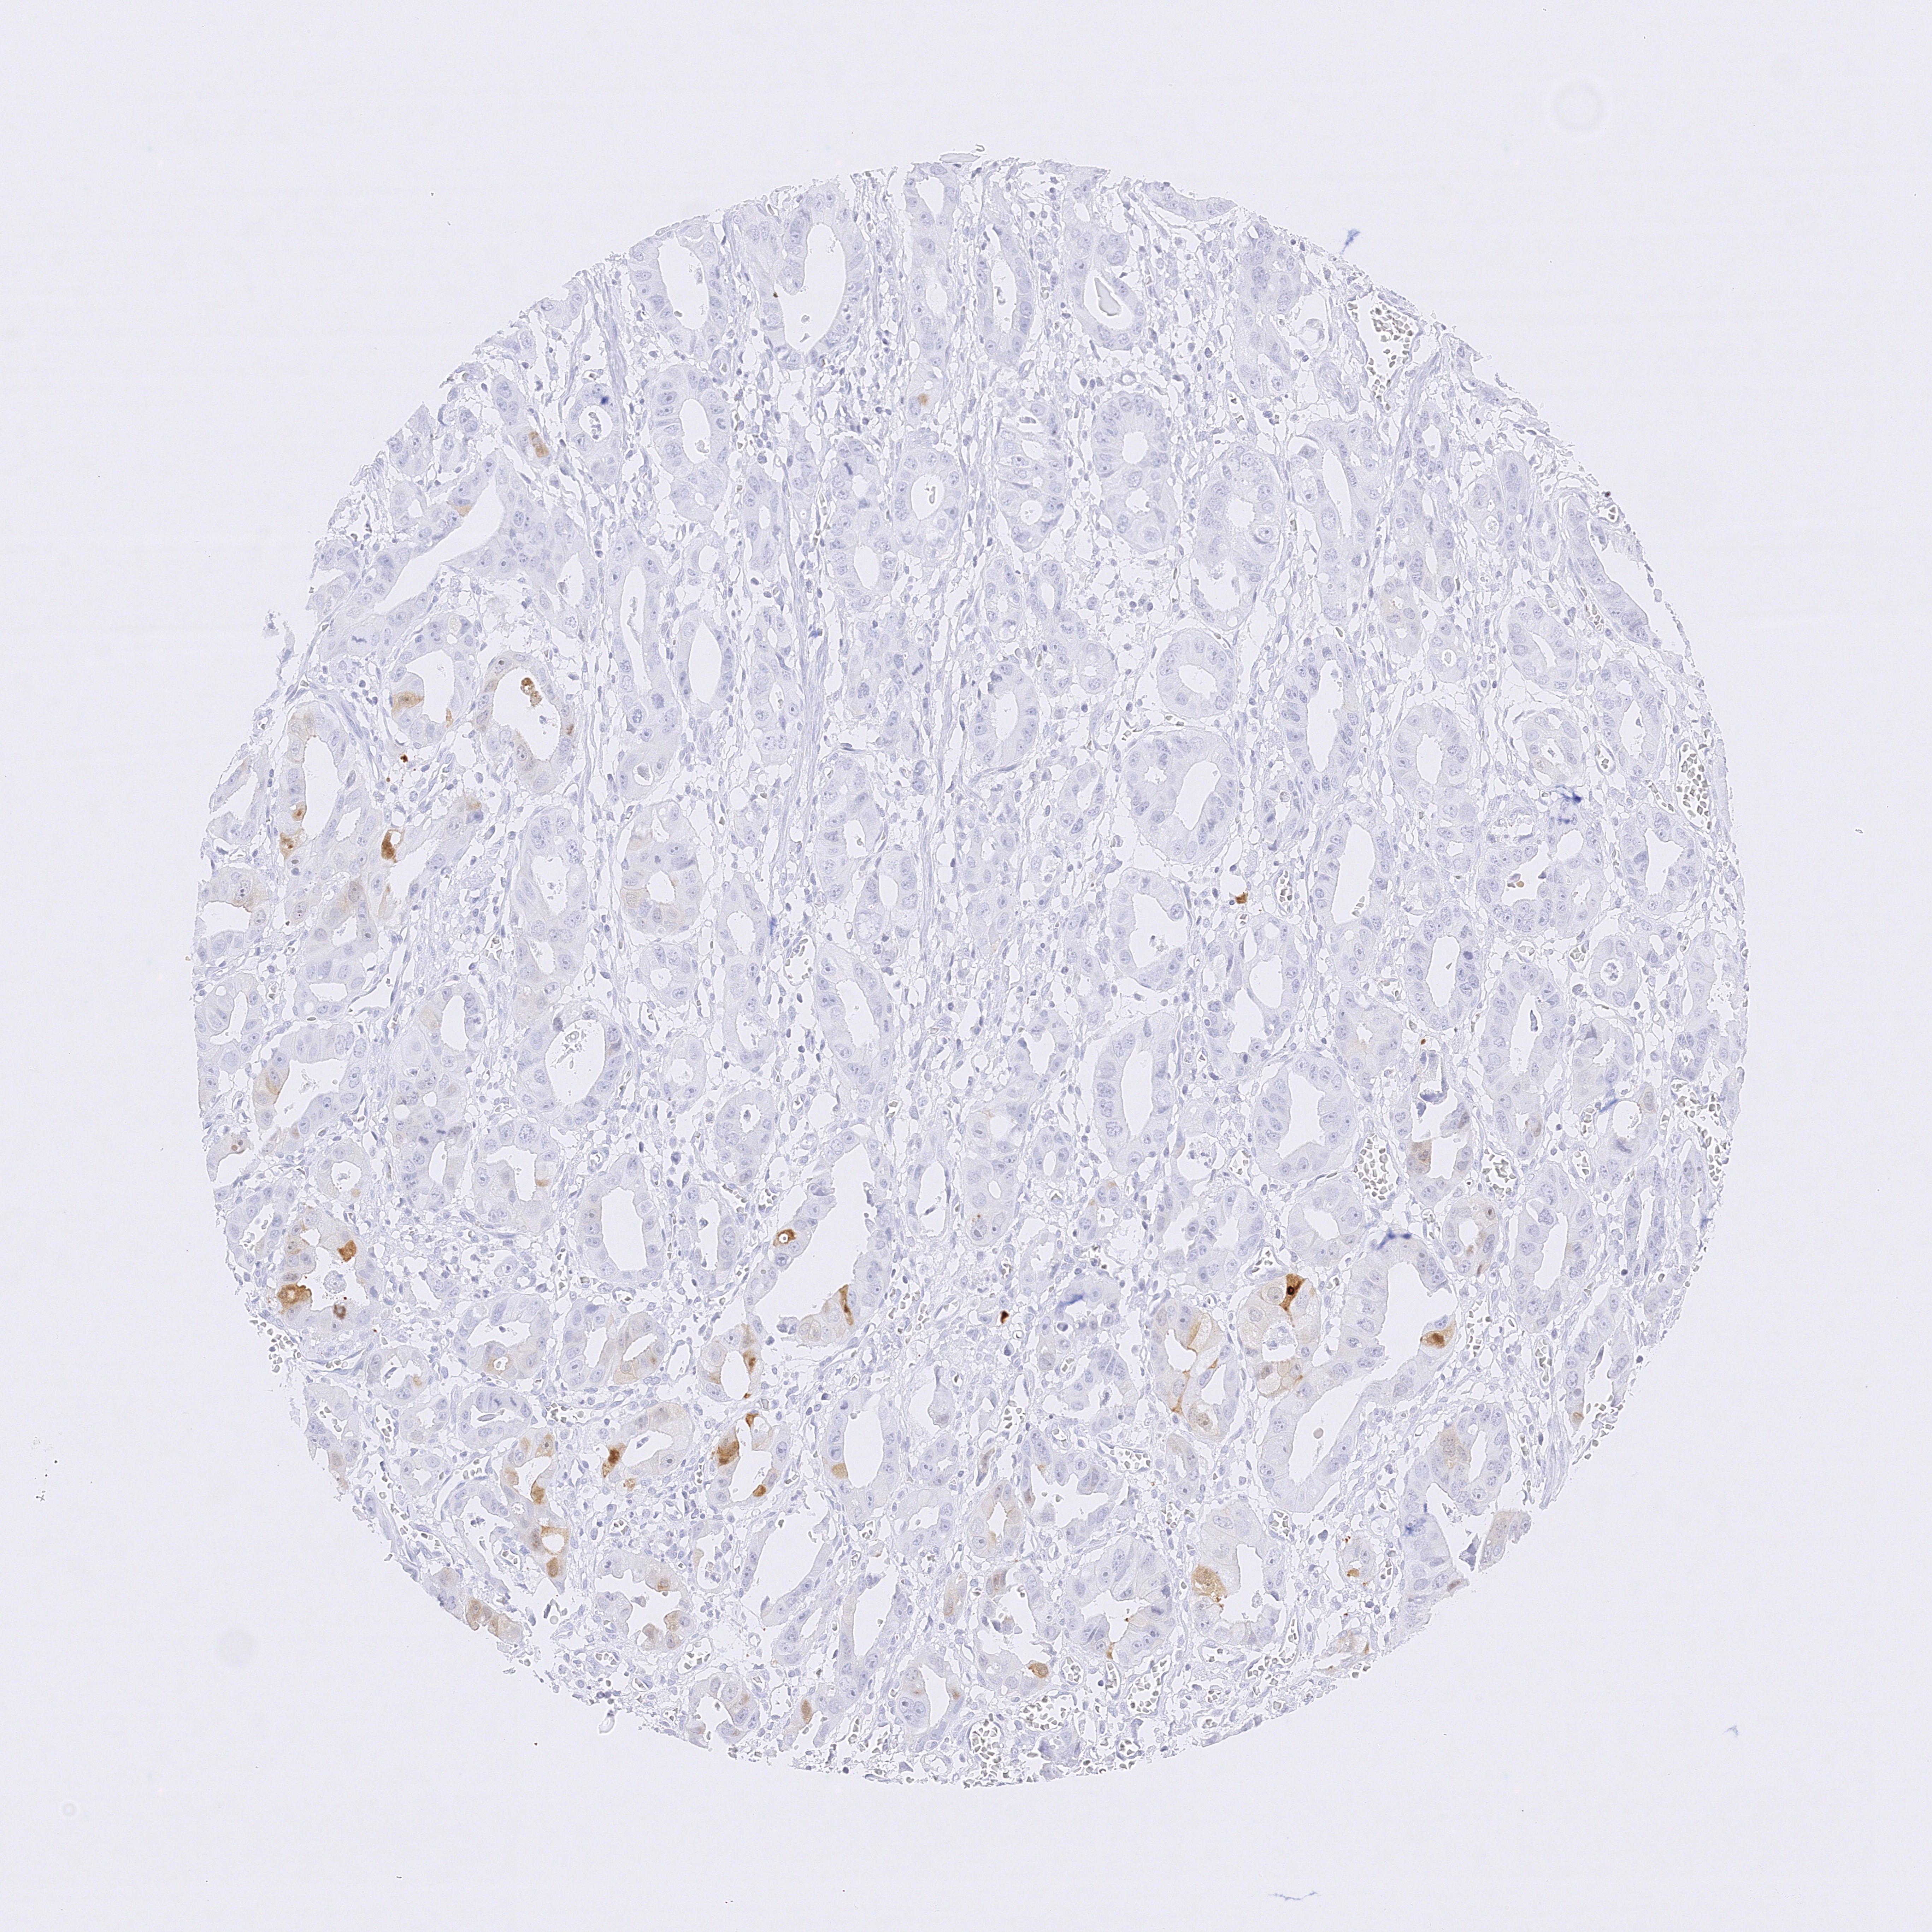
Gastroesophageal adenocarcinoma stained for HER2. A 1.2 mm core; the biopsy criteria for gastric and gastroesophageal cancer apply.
Score 1+, which is negative.